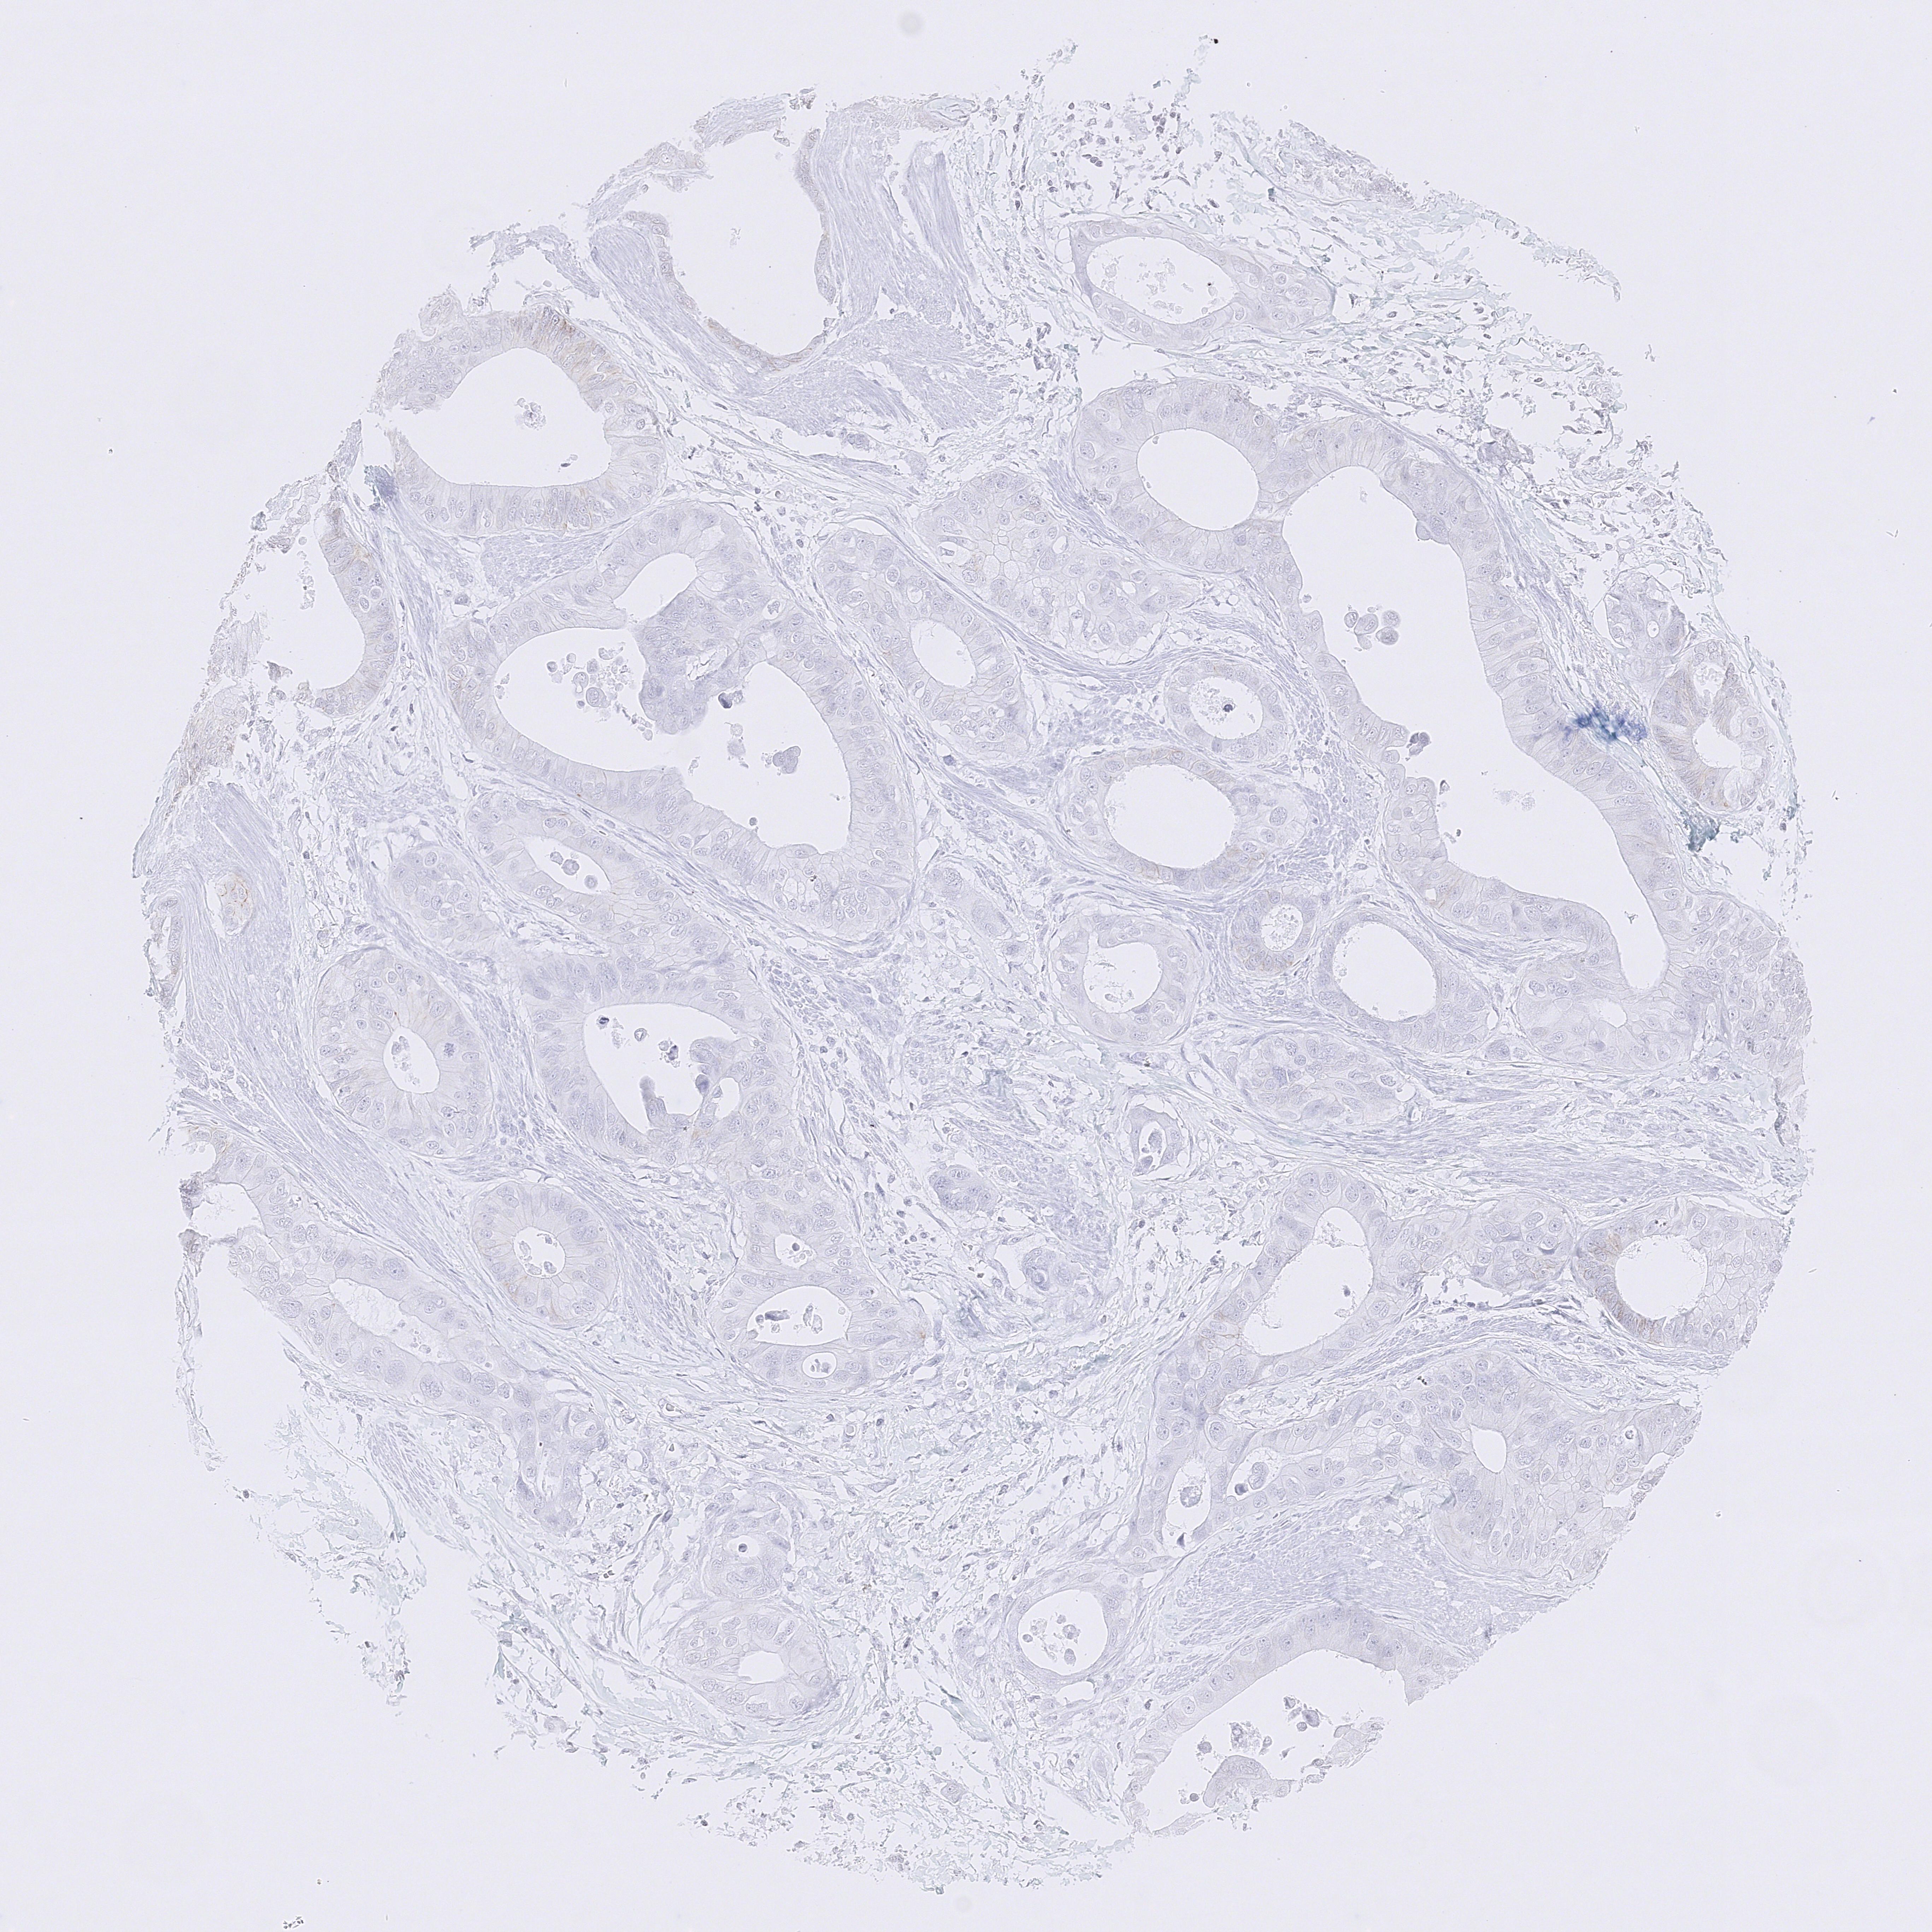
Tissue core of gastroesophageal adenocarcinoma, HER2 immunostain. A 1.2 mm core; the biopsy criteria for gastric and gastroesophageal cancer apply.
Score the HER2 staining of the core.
HER2 IHC score: 0, negative. This score means no membrane staining, or staining in fewer than 5 tumor cells.